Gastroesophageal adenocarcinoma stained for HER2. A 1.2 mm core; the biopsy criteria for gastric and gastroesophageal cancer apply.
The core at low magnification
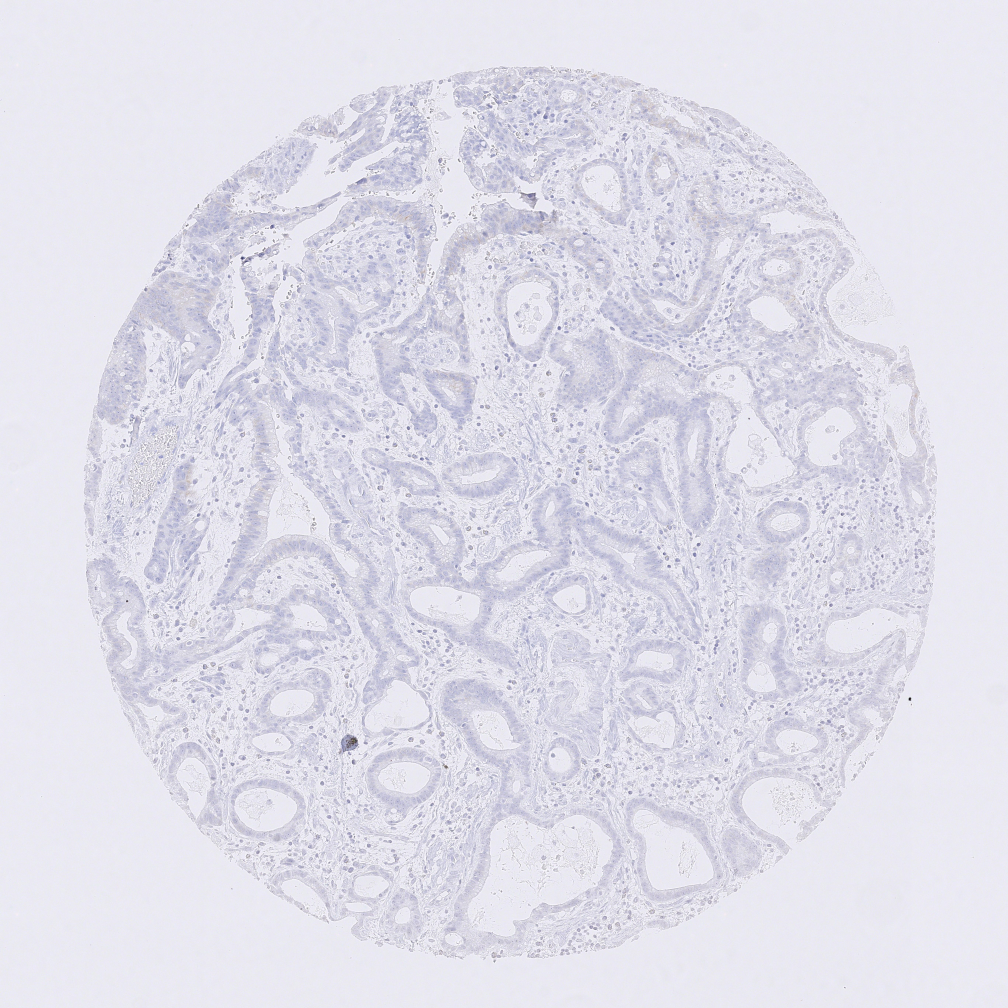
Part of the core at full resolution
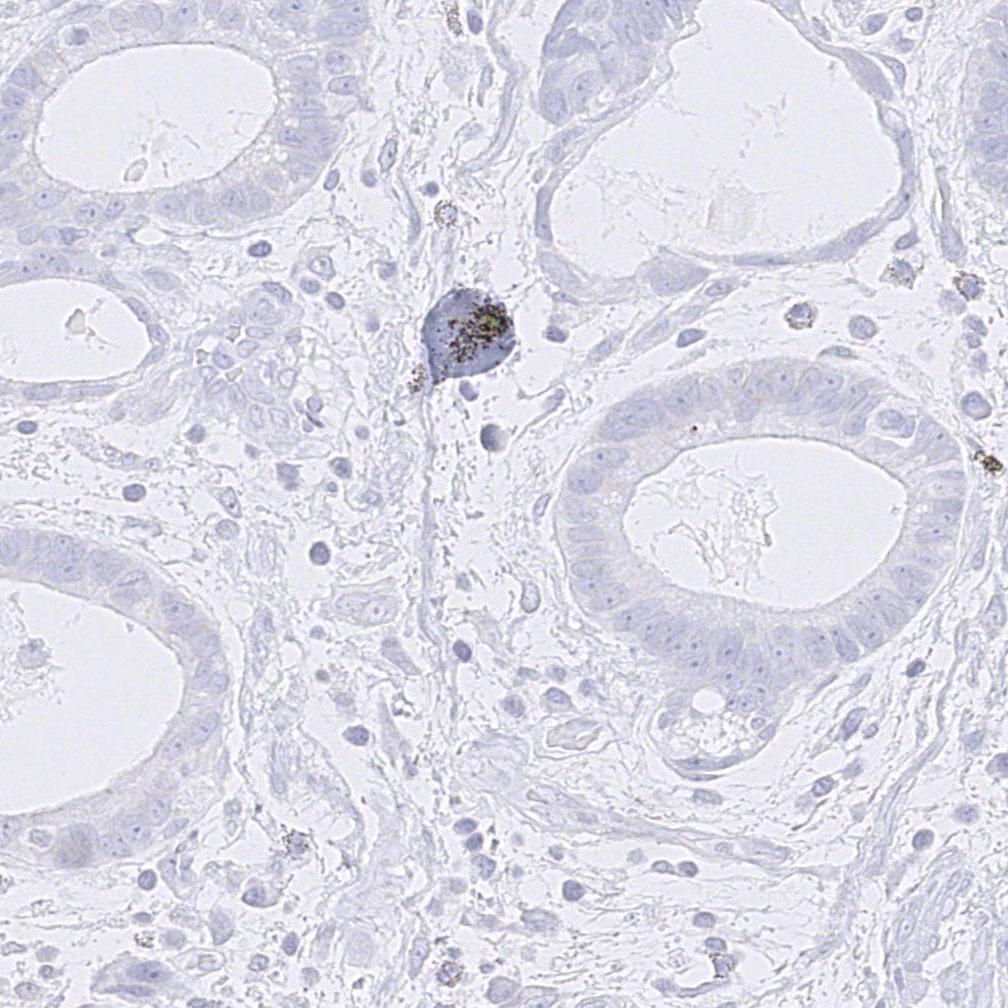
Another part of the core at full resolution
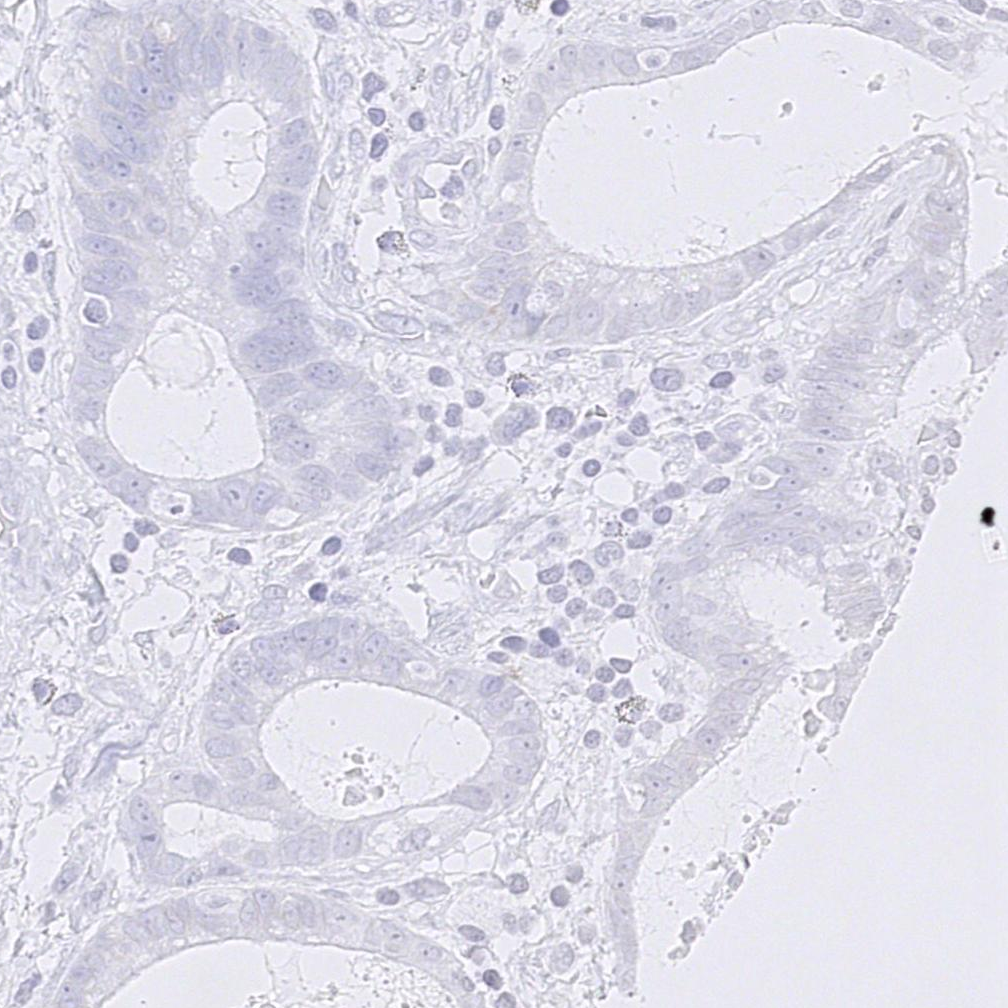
IHC score: 0
Interpretation: negative